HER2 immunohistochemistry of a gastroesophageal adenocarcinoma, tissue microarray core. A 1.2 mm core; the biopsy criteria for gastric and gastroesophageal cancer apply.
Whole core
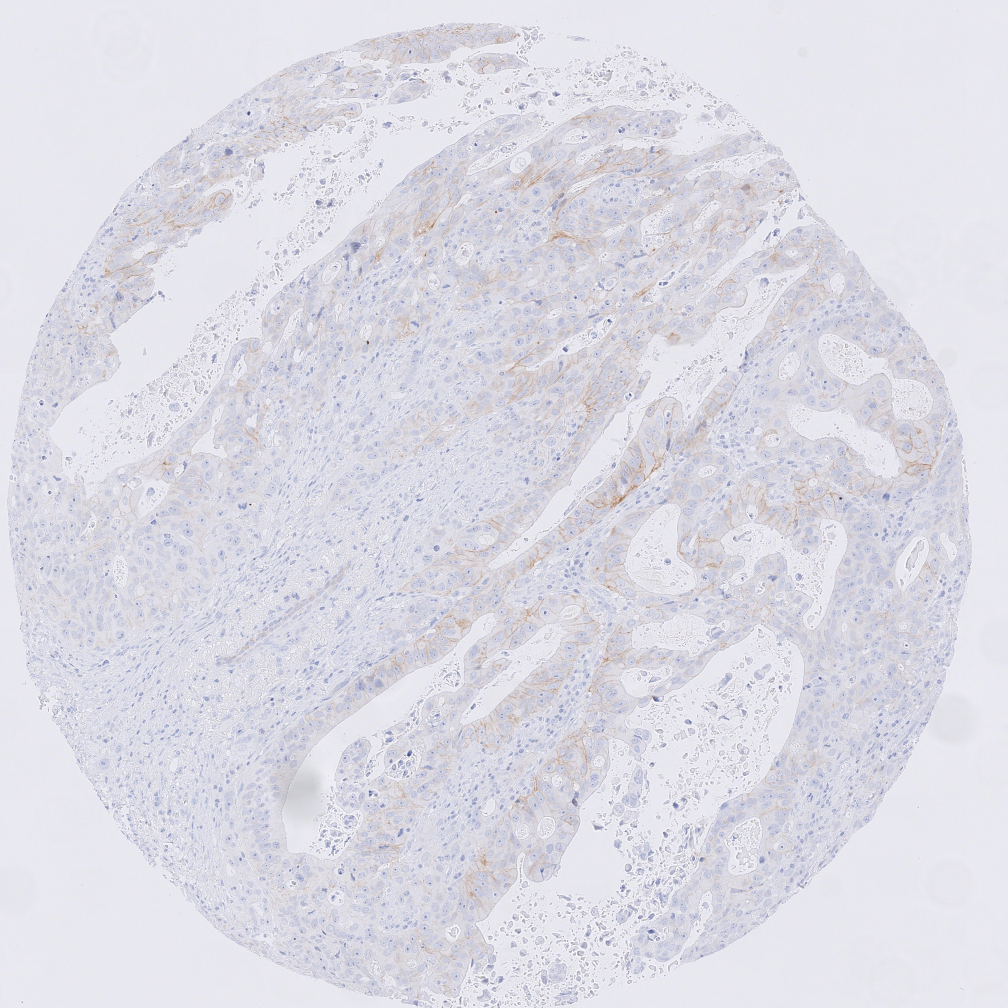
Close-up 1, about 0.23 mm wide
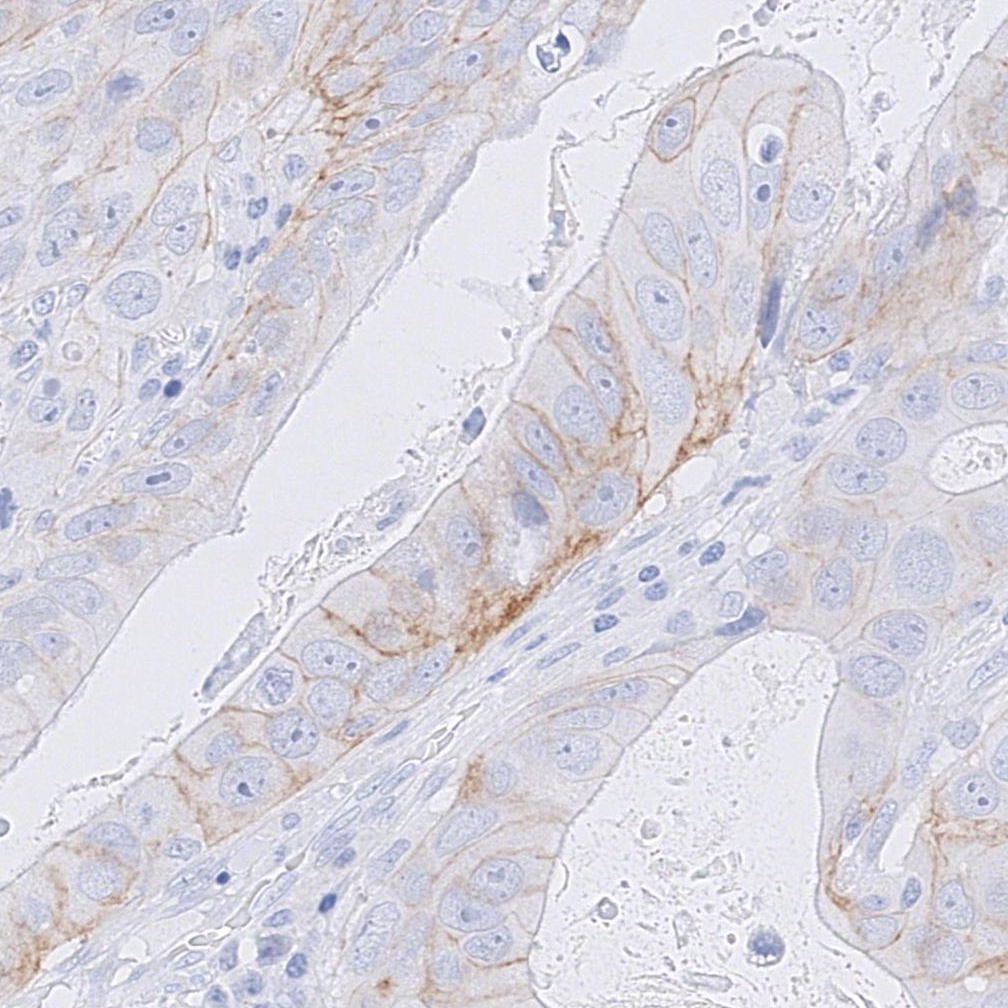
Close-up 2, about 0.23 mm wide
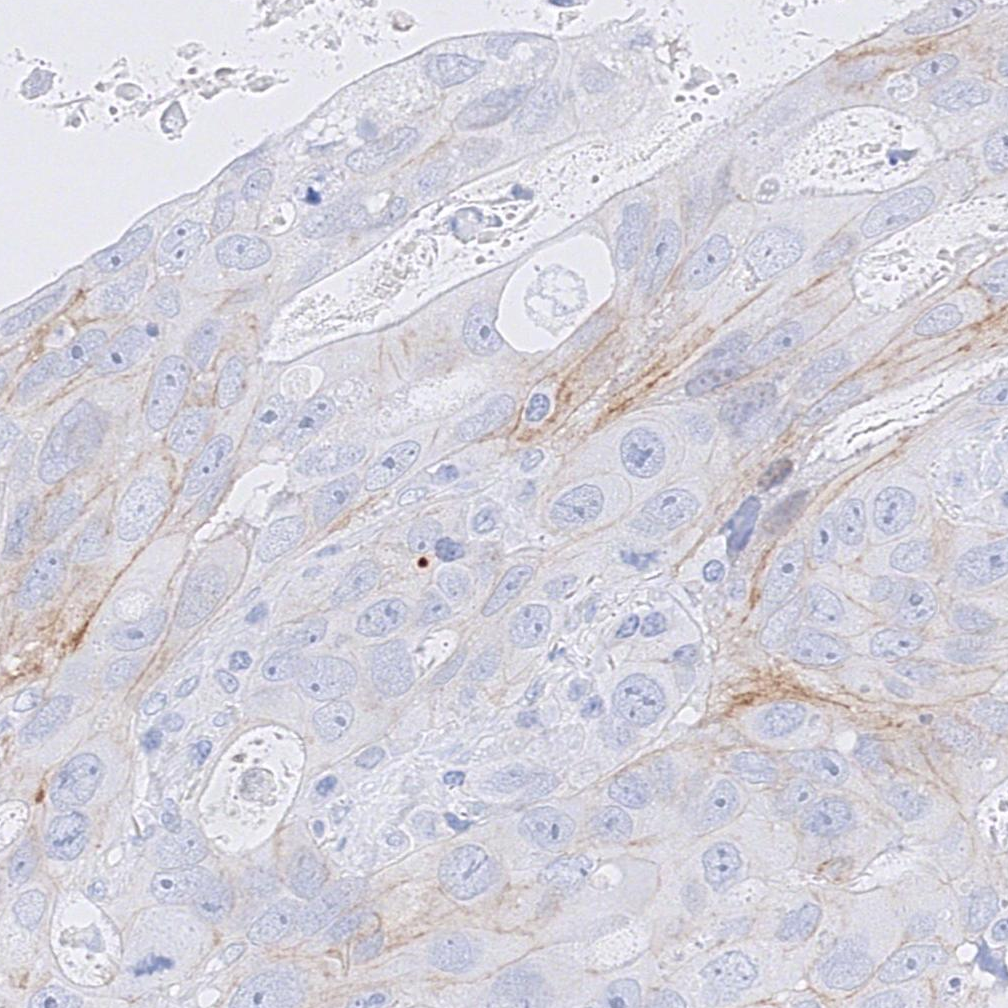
{"her2_status": "negative"}